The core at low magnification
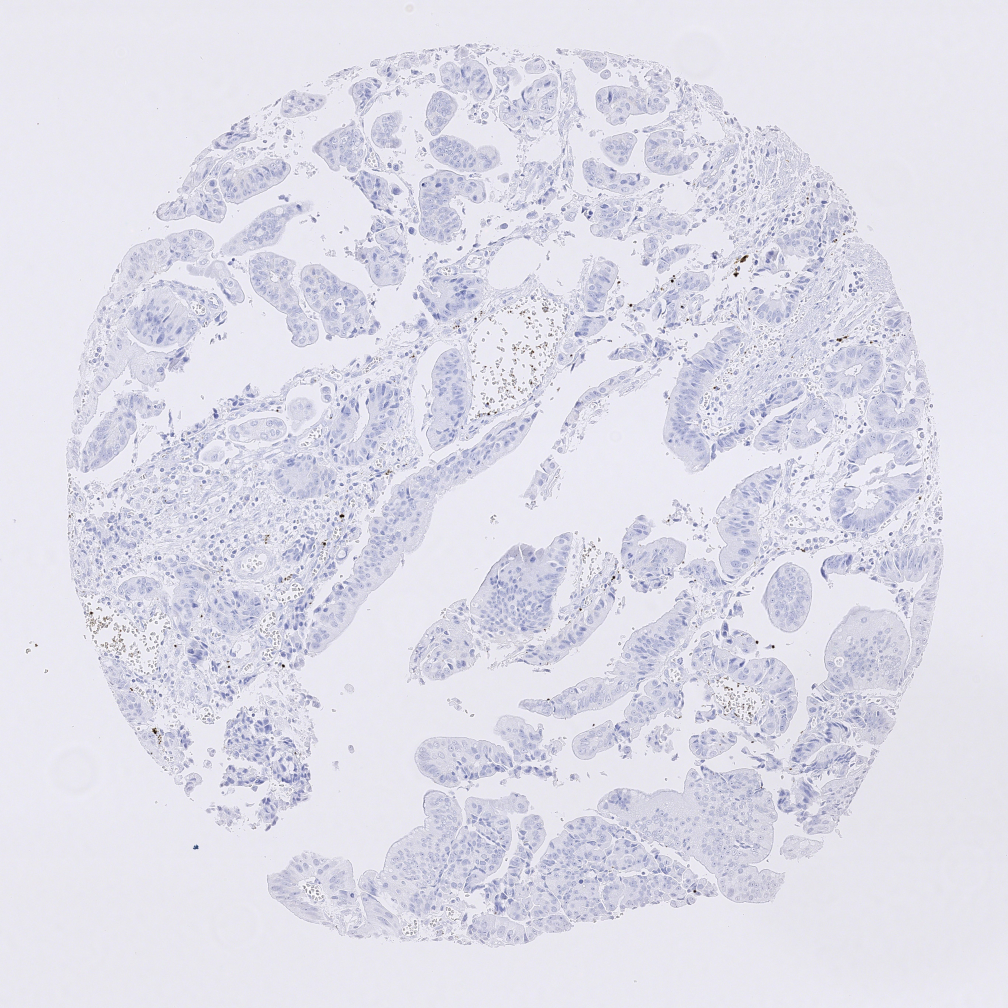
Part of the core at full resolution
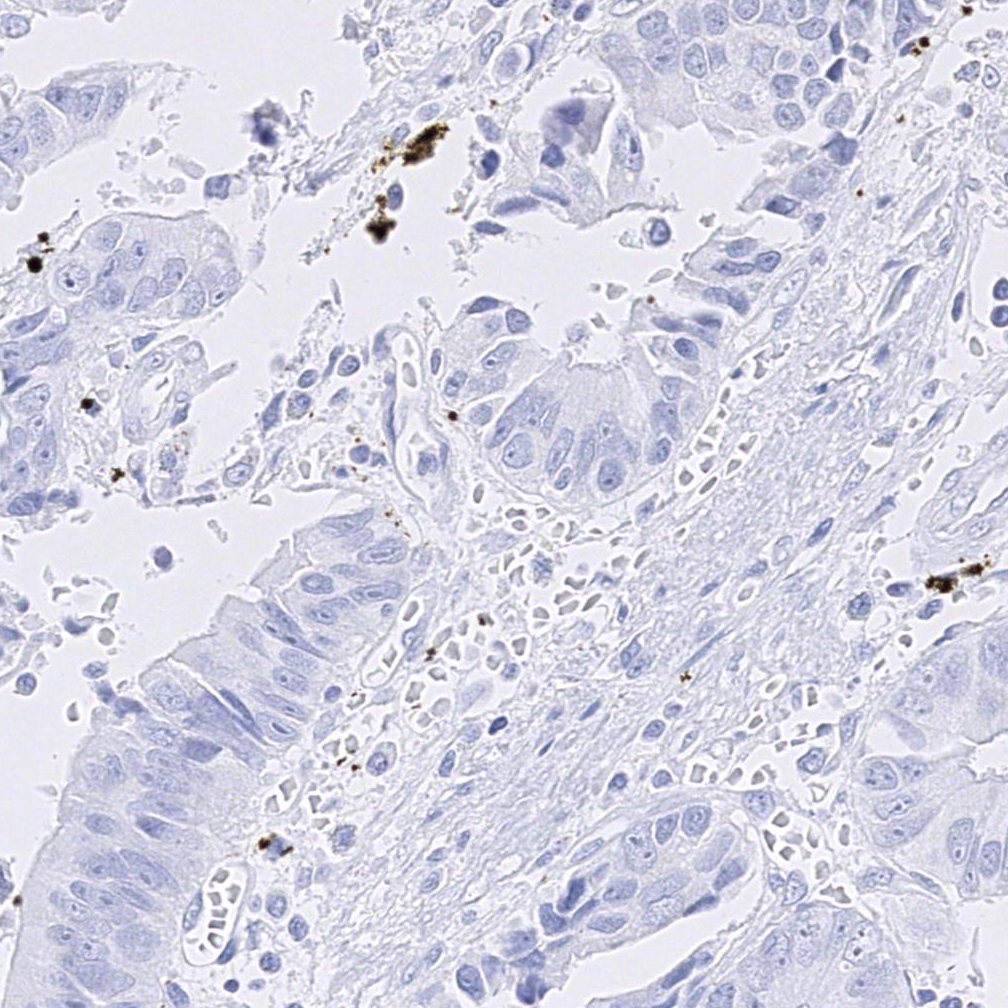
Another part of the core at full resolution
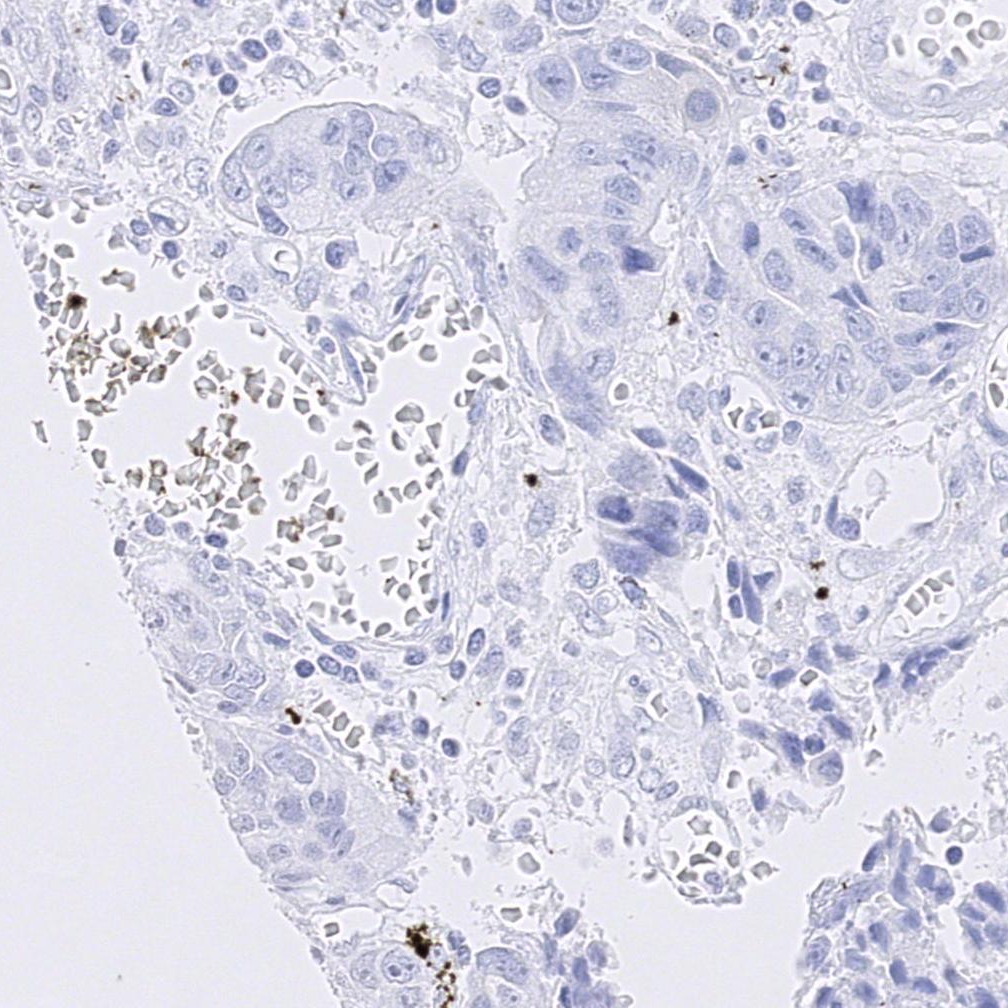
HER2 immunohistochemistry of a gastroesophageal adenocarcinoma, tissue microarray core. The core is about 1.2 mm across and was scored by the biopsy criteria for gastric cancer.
HER2 score: 0
Interpretation: negative